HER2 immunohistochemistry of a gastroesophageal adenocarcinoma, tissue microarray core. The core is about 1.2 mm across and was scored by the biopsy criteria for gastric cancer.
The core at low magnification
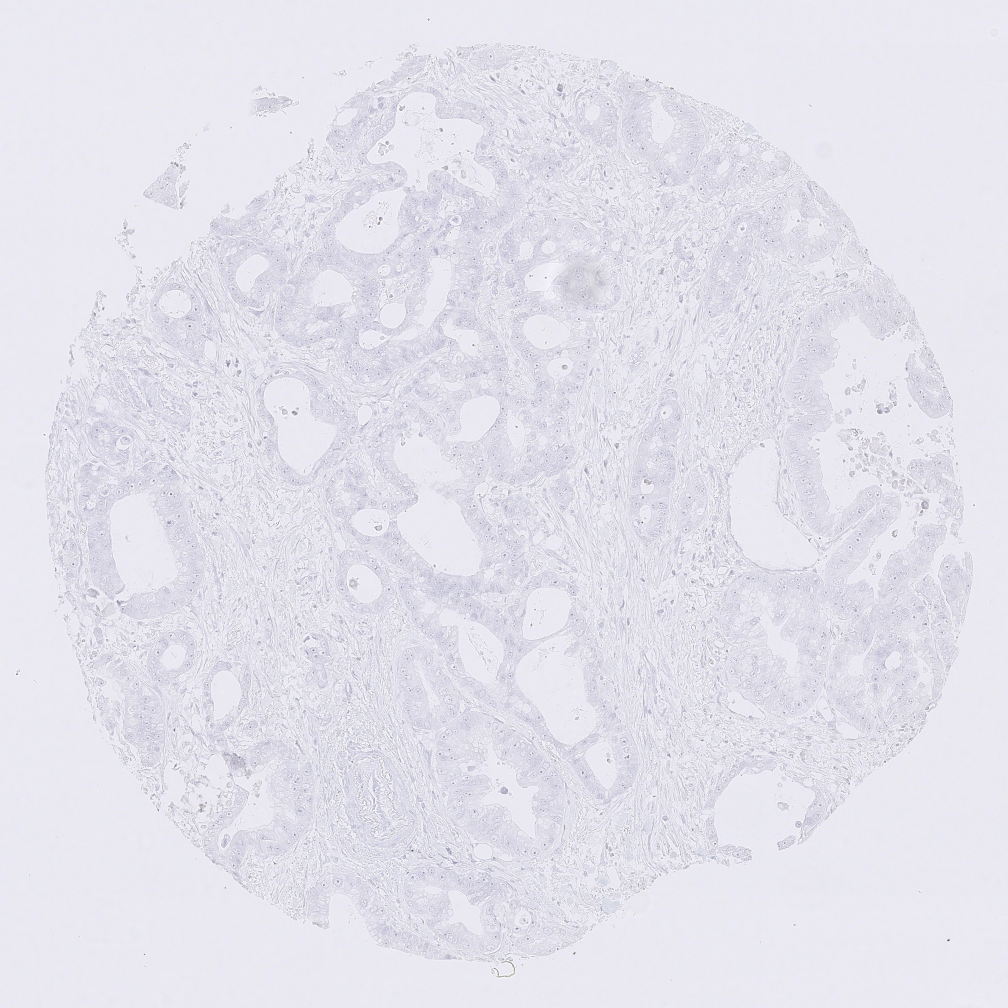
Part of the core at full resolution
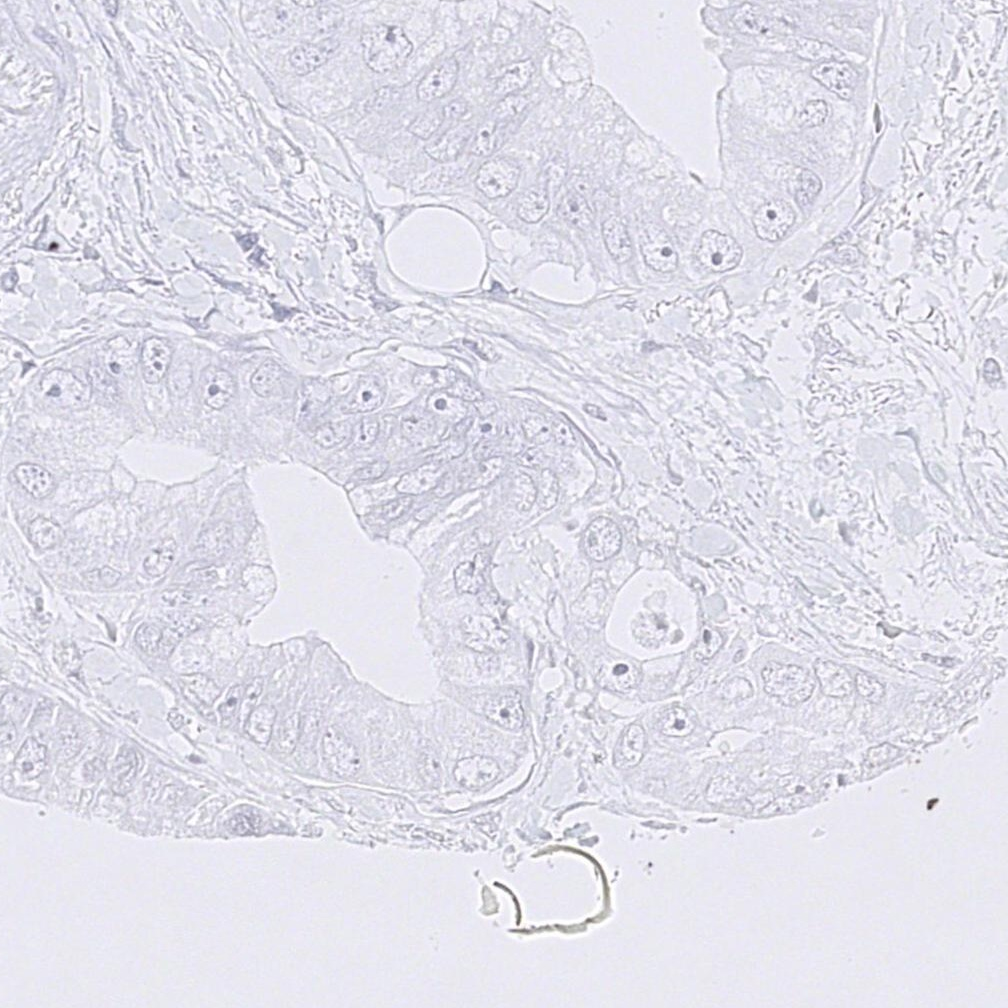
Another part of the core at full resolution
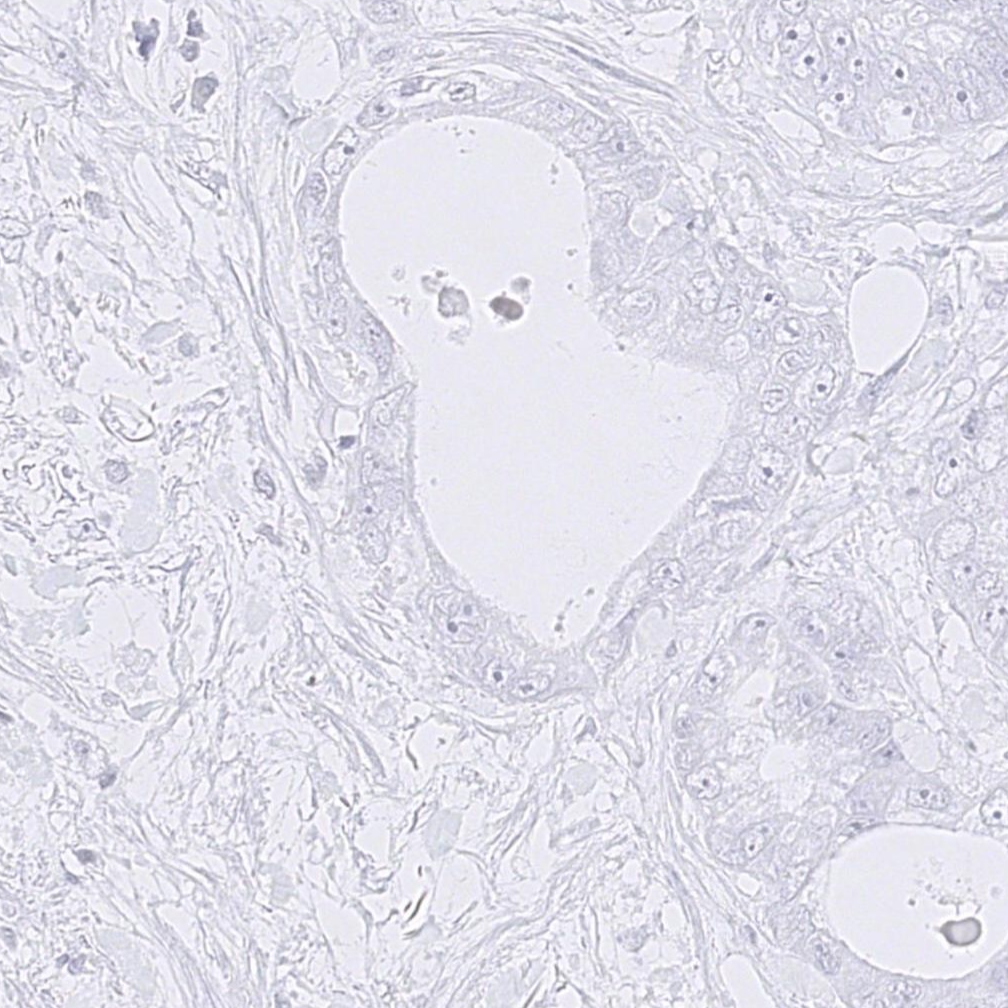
HER2 IHC score: 0
Interpretation: negative